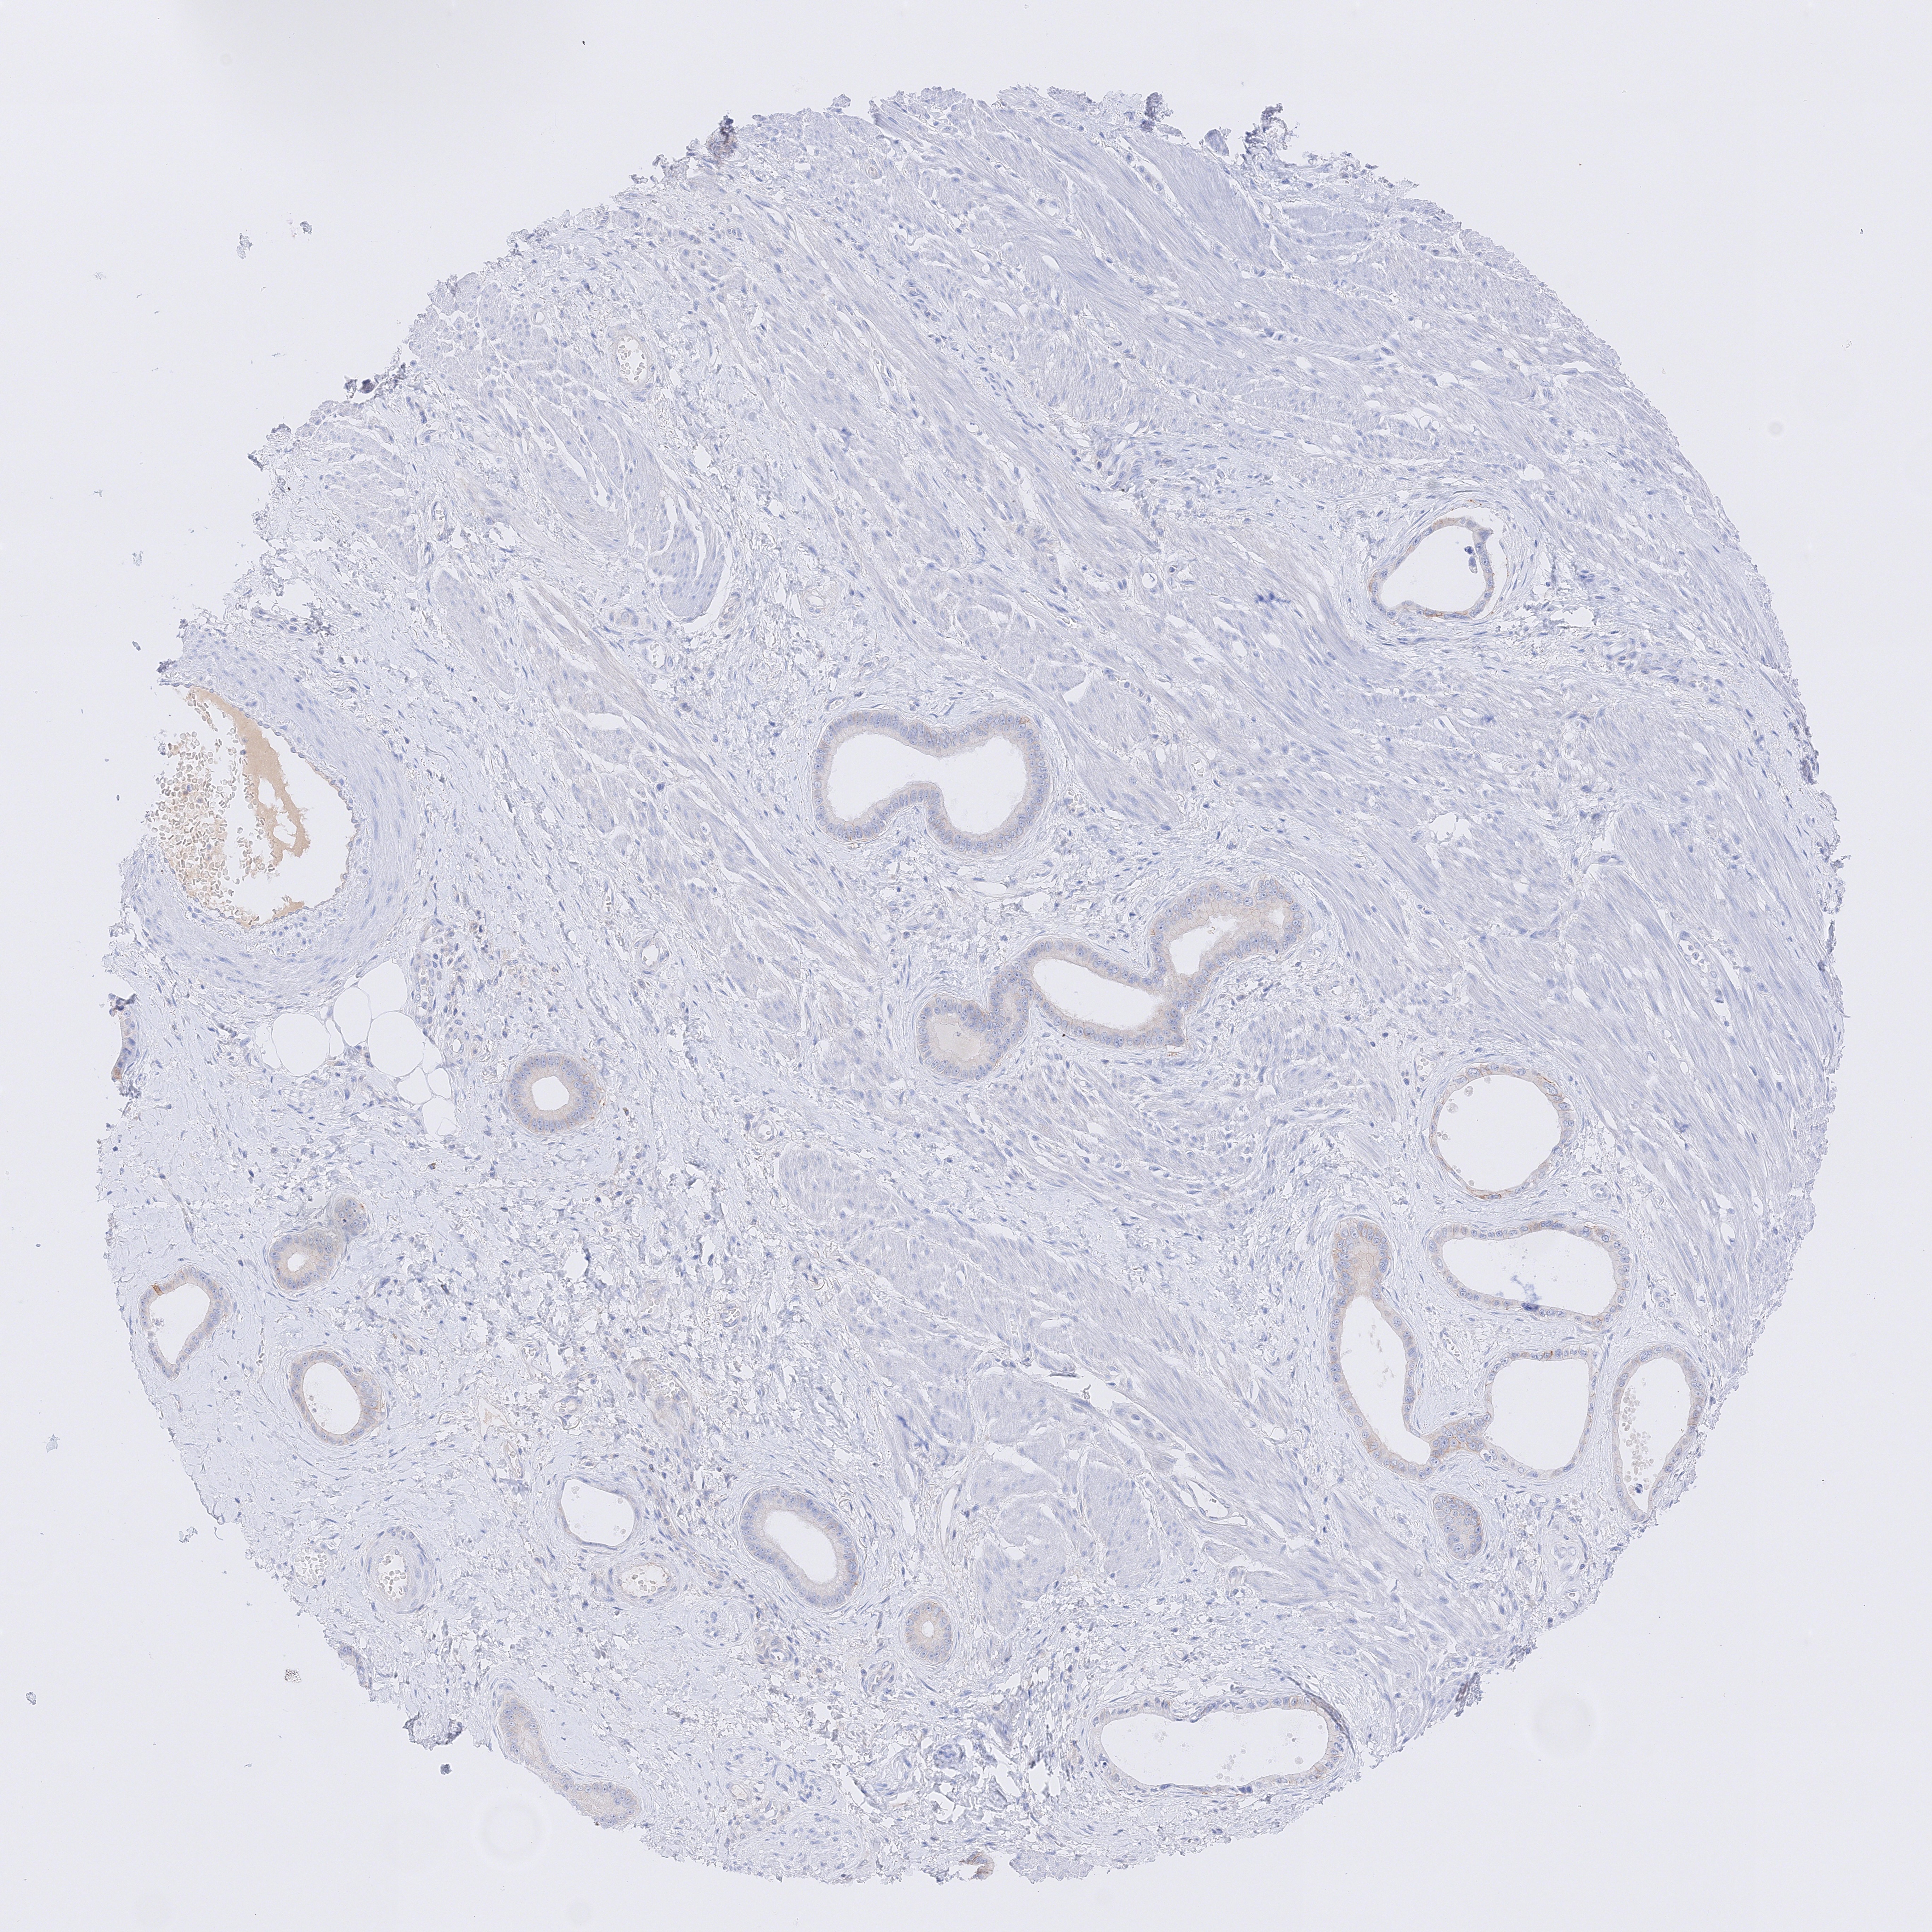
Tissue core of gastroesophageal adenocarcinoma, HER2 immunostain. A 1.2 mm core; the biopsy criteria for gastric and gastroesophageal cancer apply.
This core's HER2 status is negative.